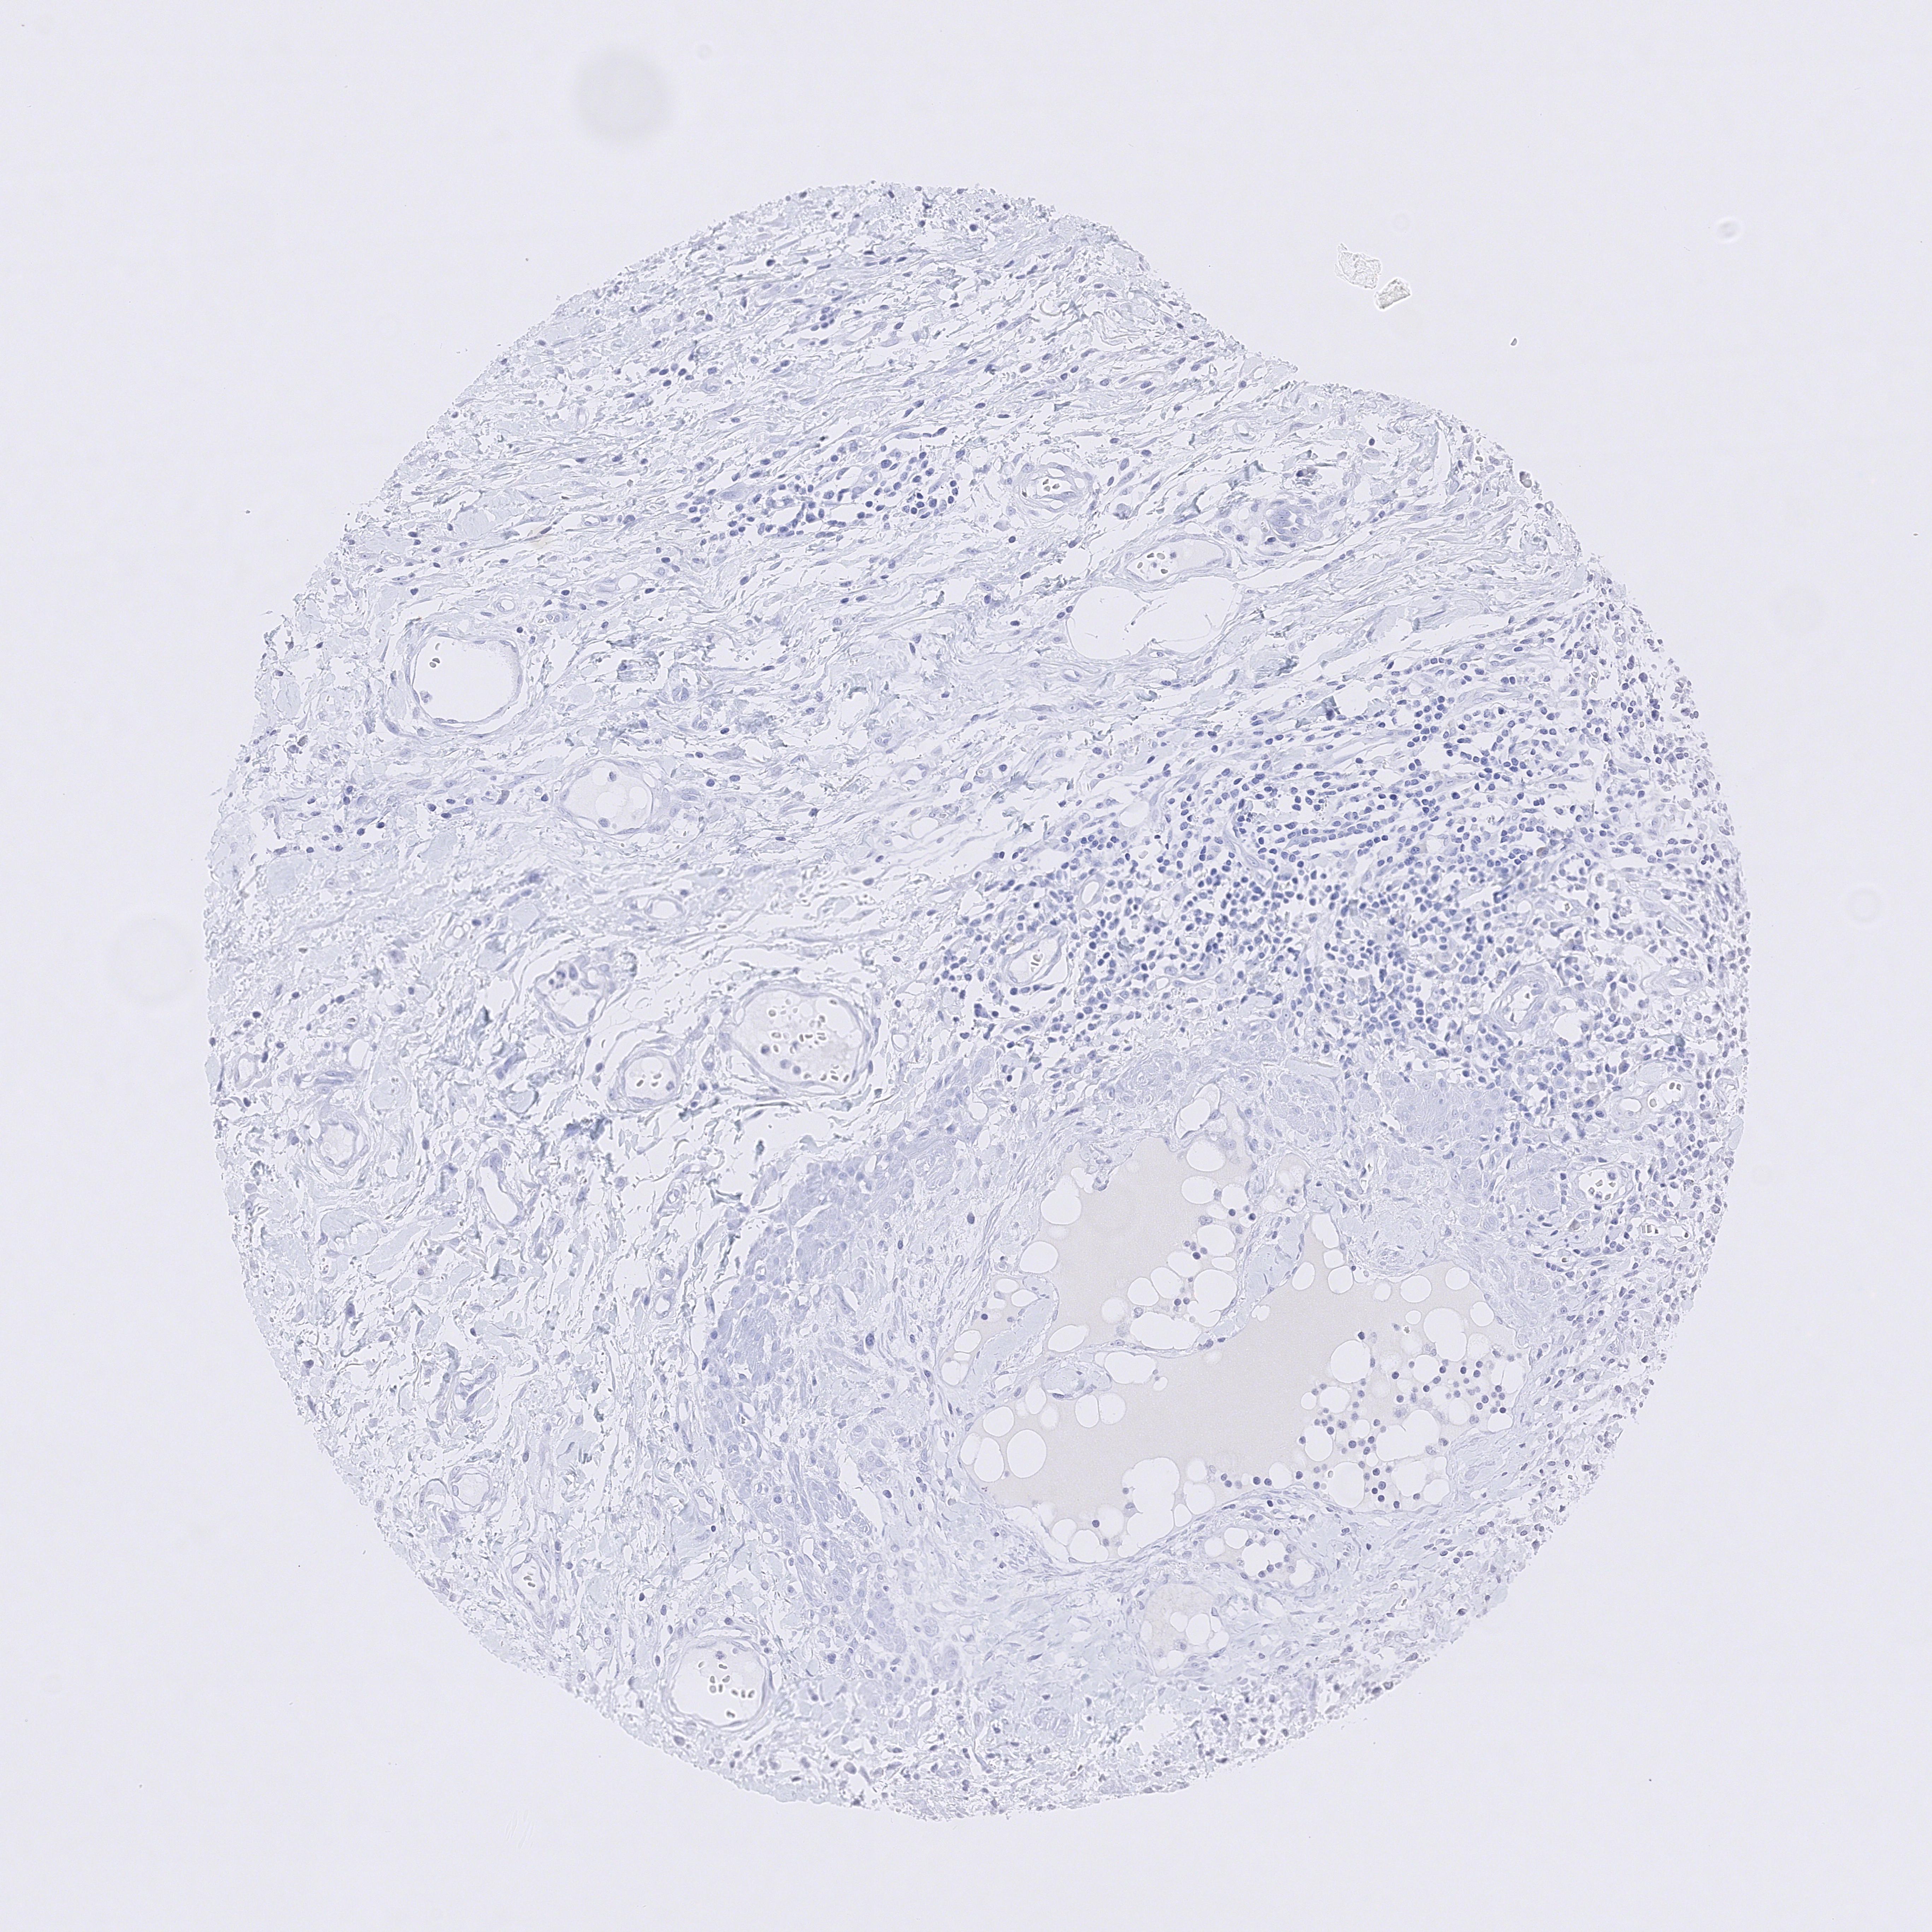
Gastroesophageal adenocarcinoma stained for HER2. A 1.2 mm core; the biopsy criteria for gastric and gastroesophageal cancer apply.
HER2 score: 0
Interpretation: negative